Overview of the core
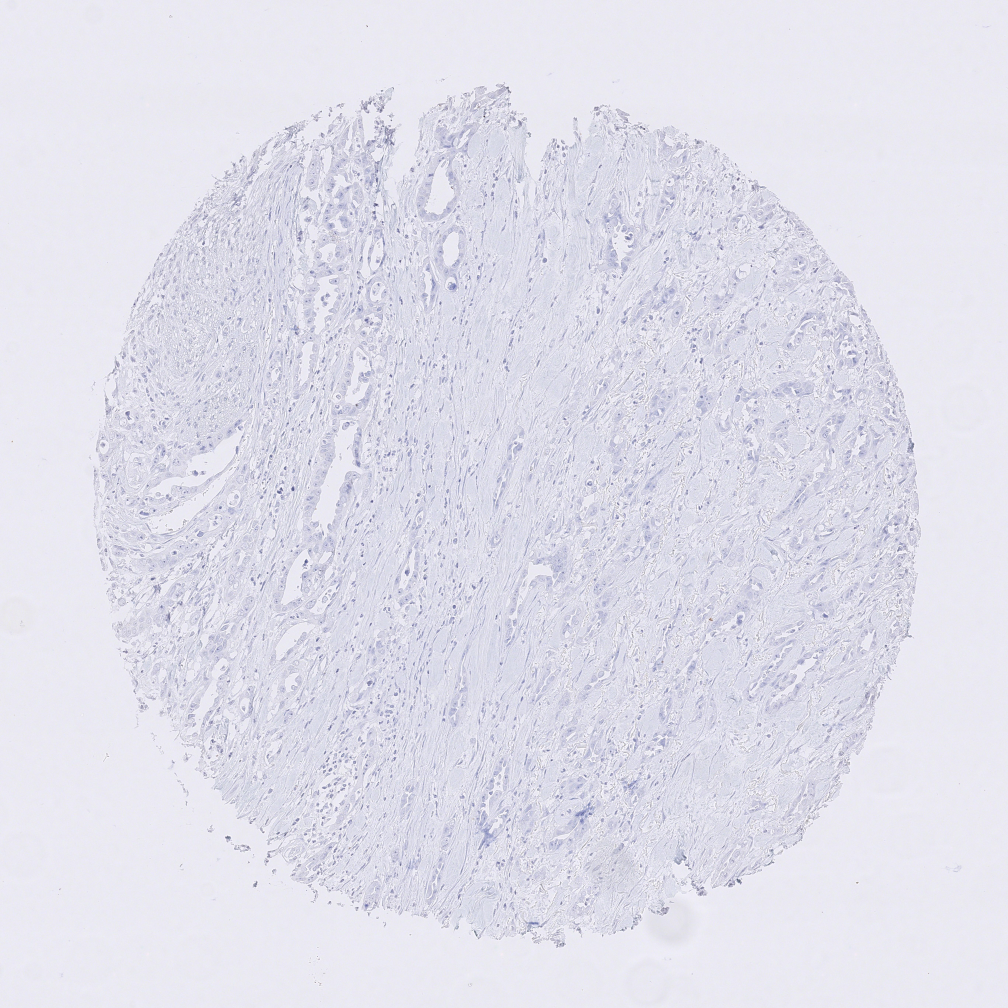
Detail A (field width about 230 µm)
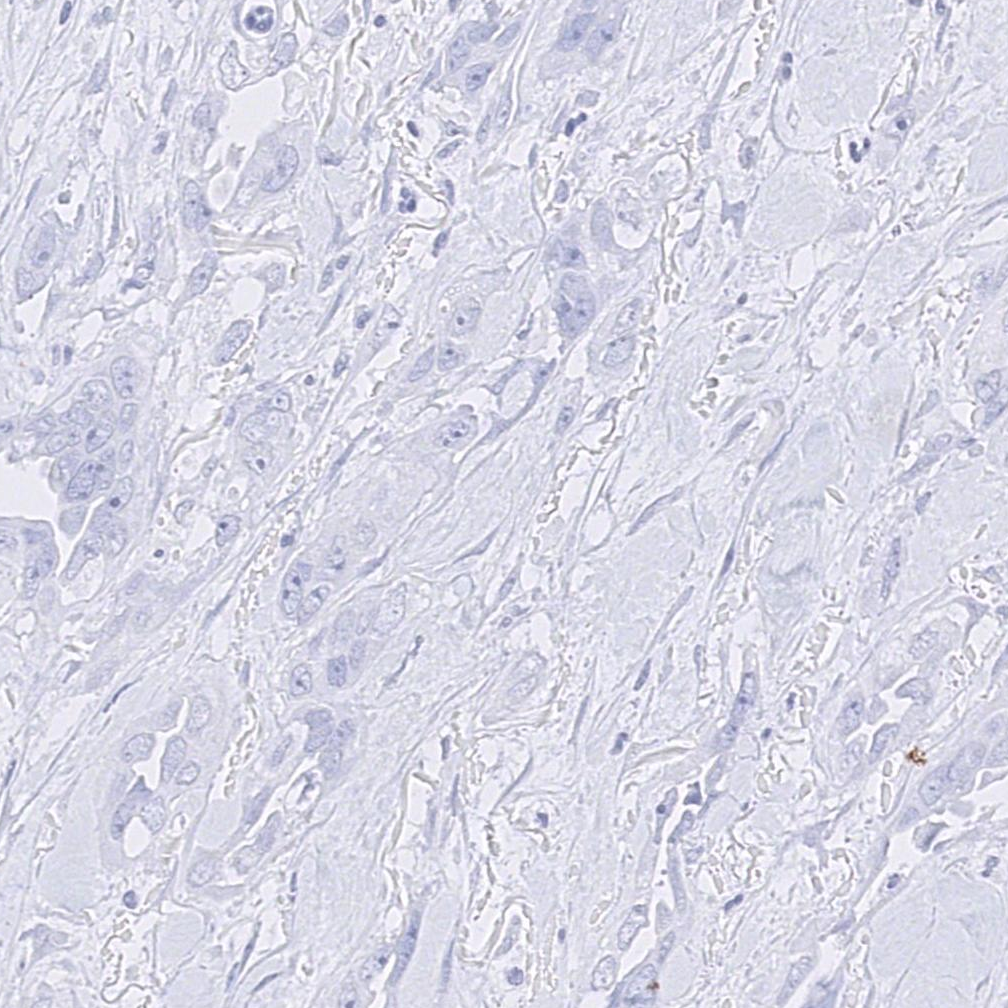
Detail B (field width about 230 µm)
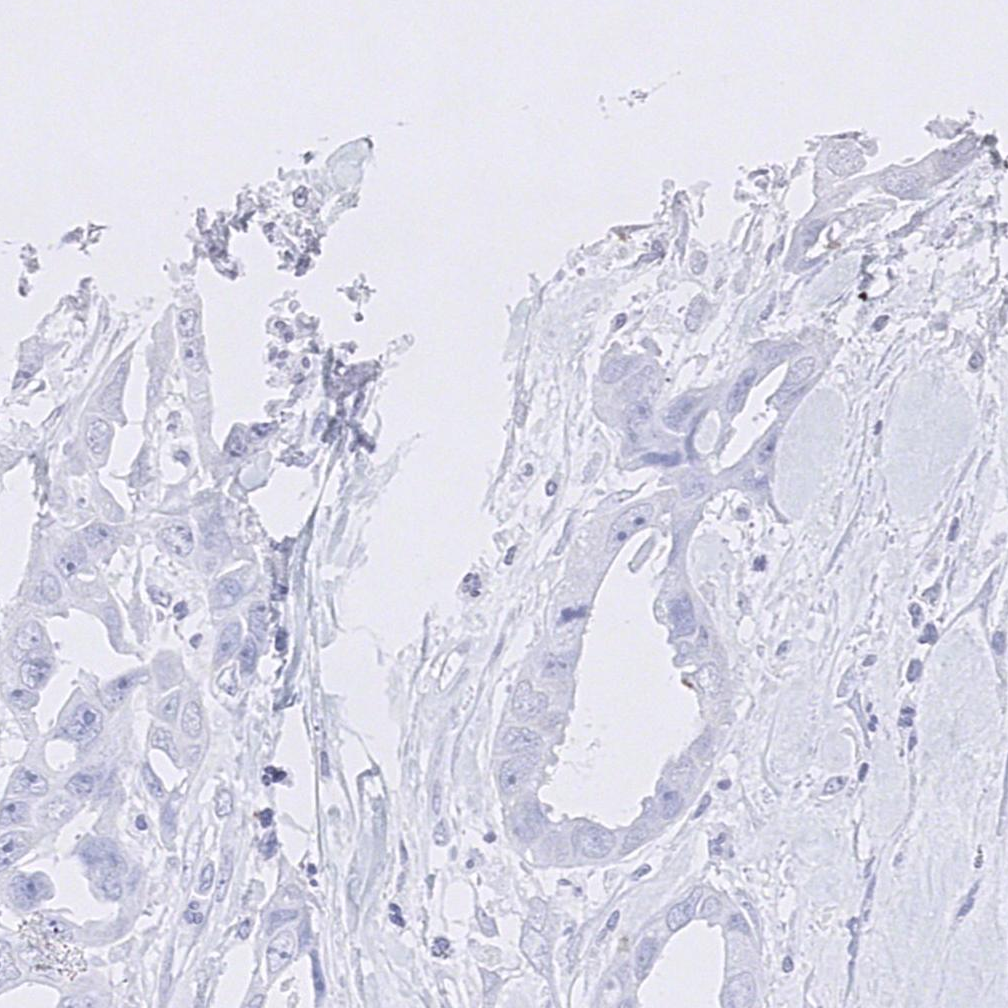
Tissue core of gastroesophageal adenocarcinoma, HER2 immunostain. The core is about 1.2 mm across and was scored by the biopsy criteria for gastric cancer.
{"her2_score": "0", "interpretation": "negative"}